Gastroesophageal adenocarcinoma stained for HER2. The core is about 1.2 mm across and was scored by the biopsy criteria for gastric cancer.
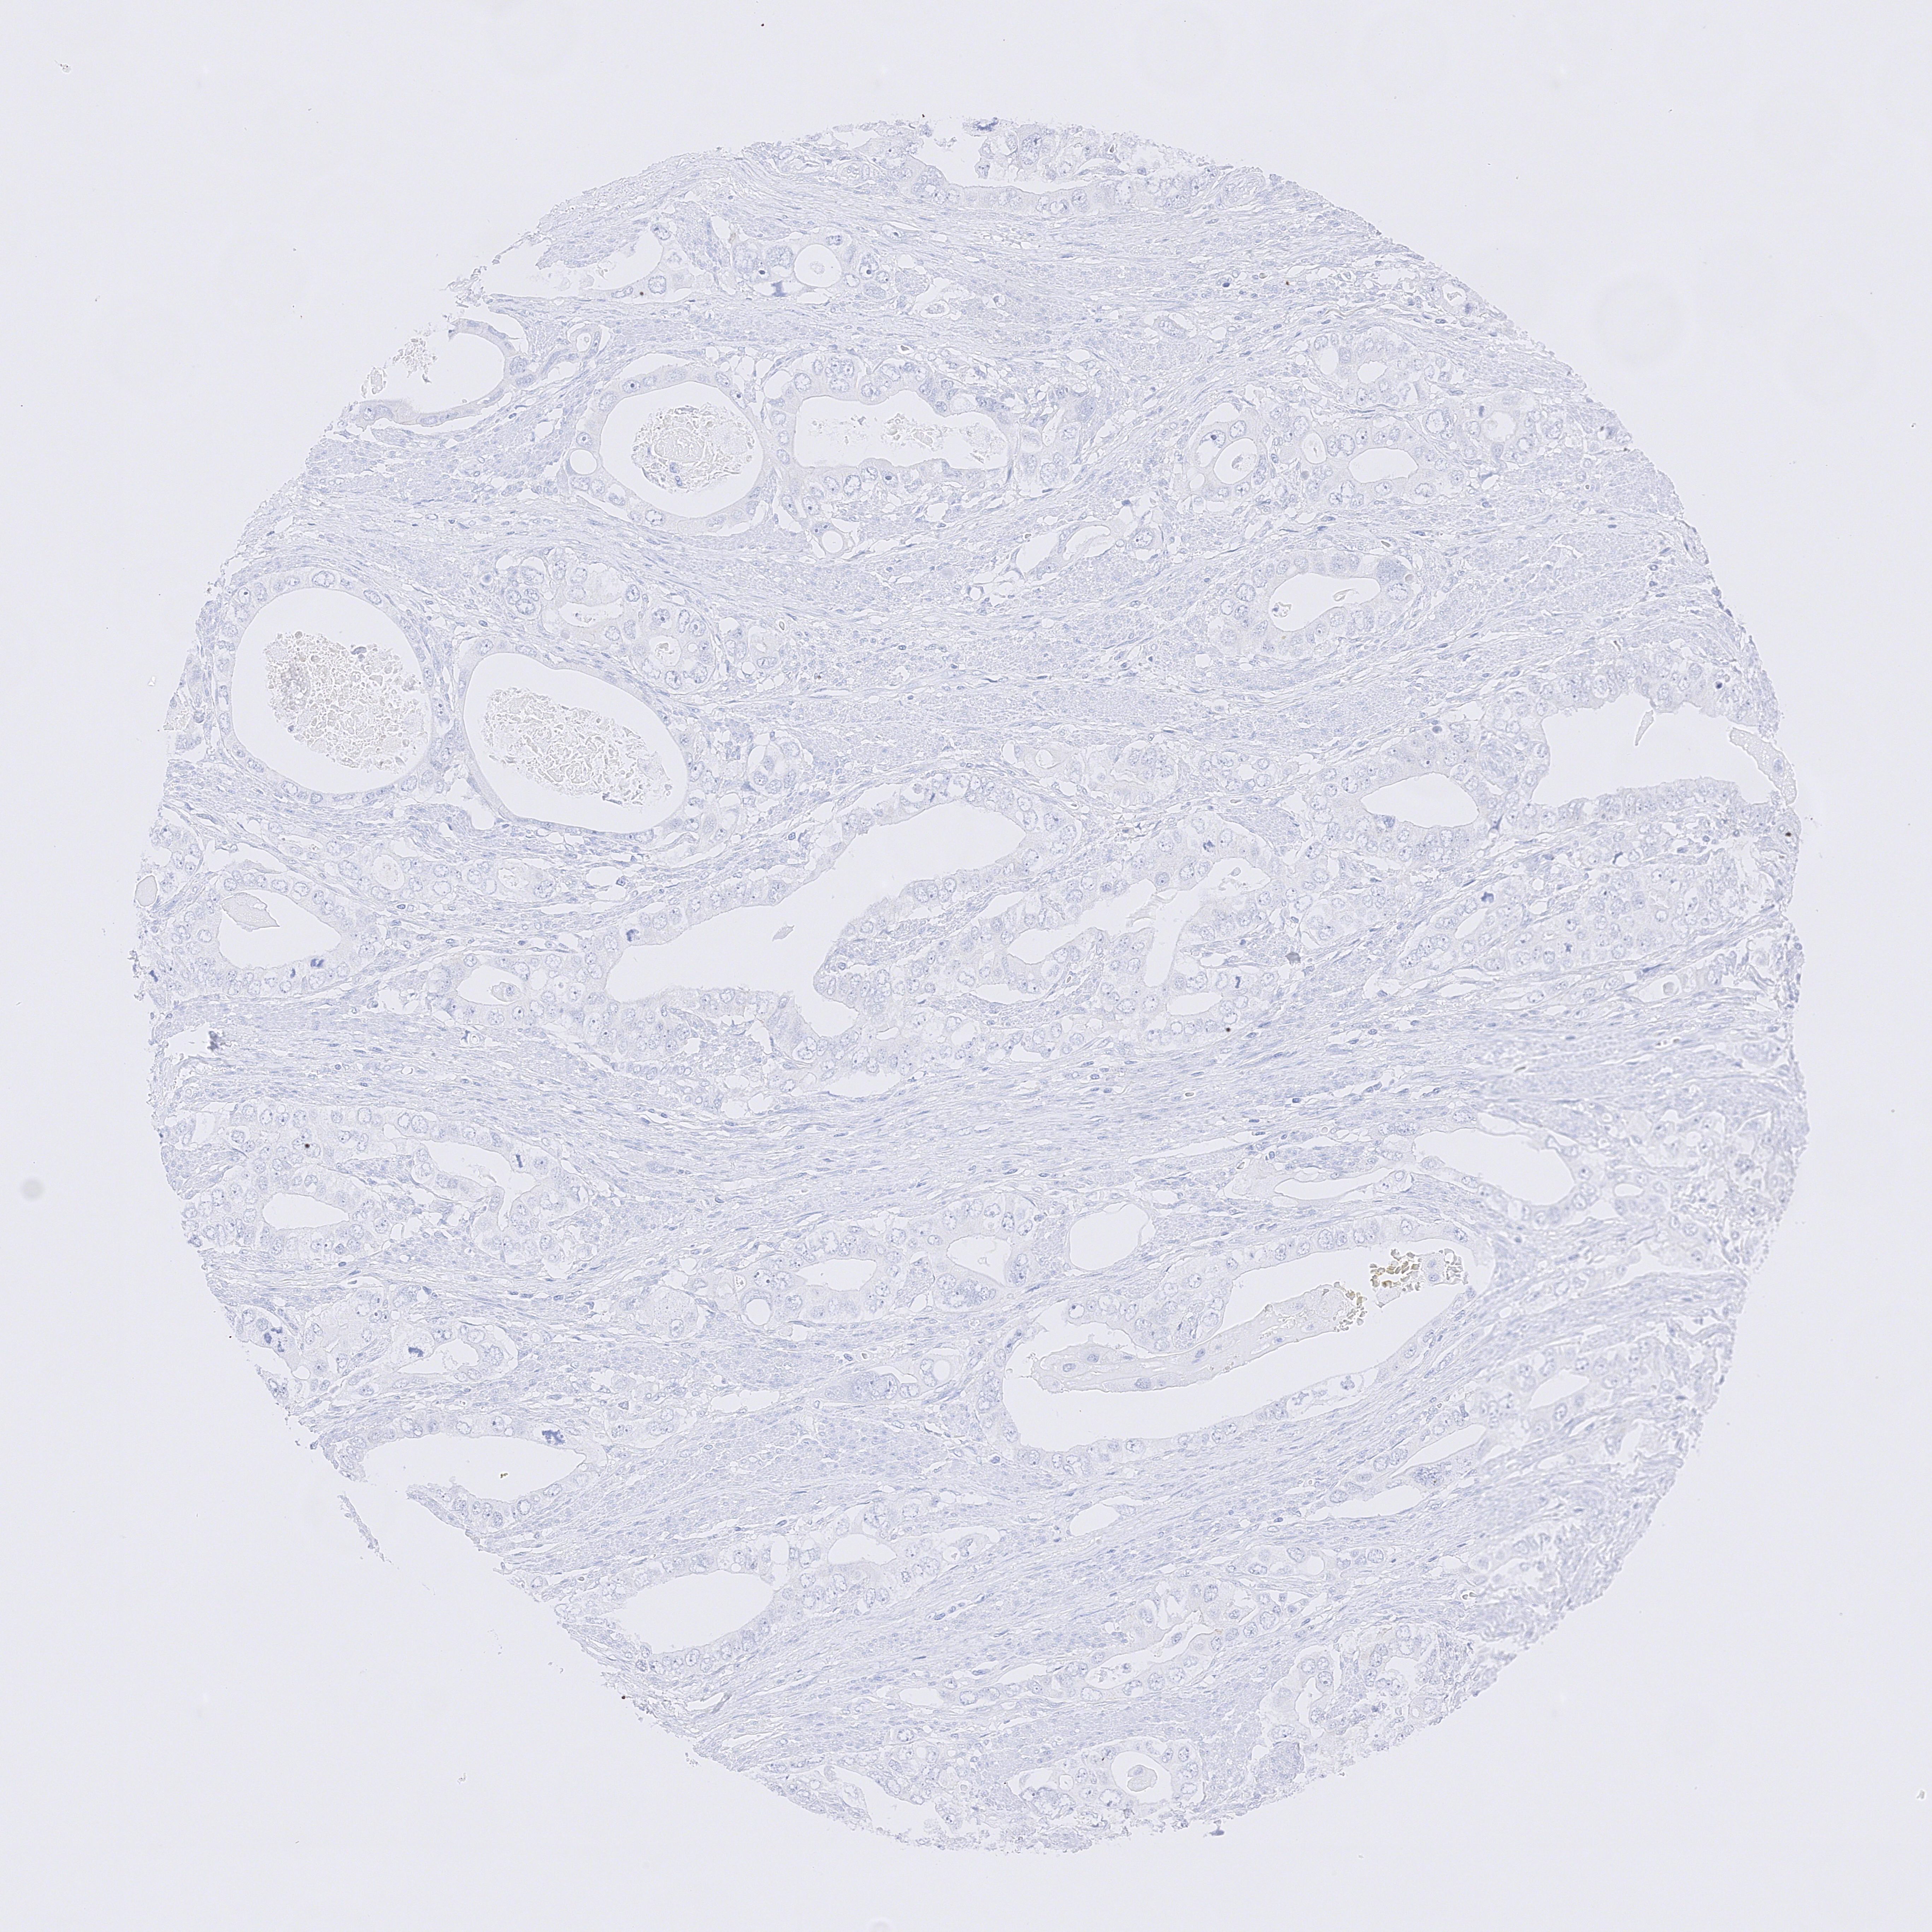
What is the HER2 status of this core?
The core is HER2-negative.